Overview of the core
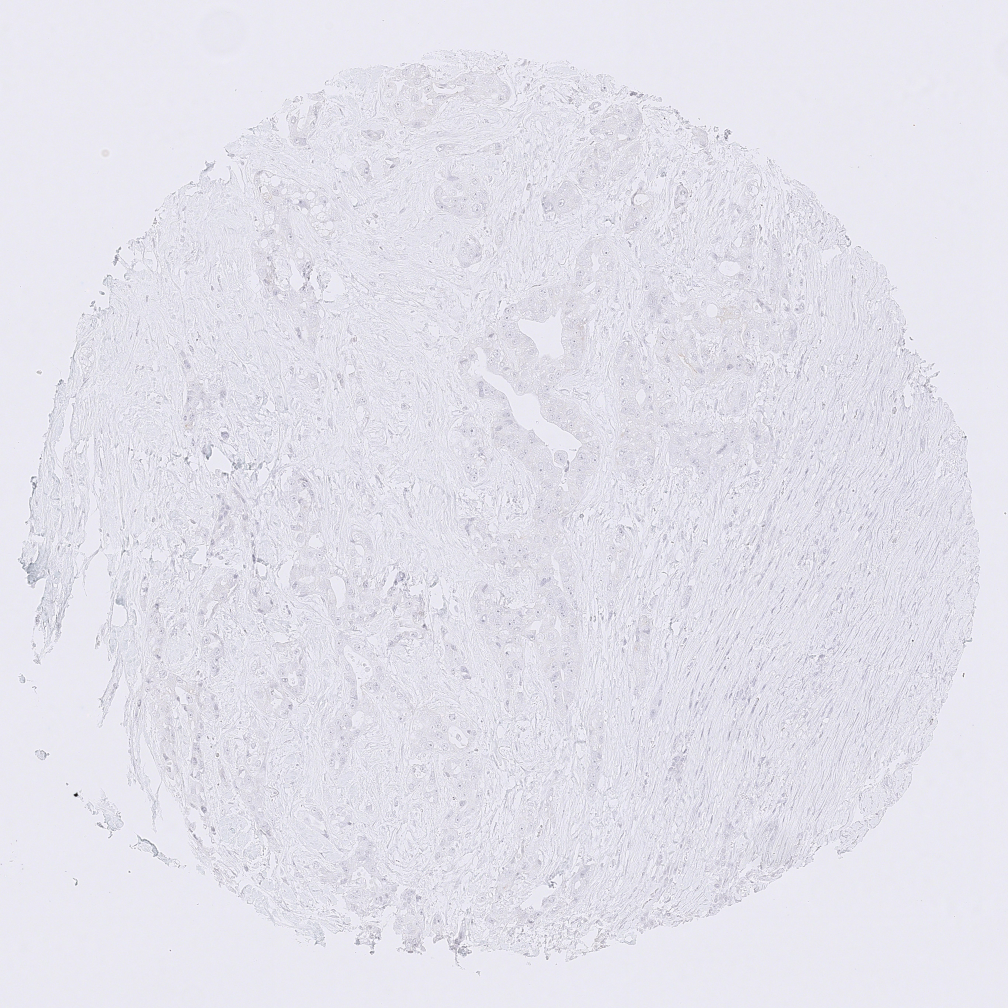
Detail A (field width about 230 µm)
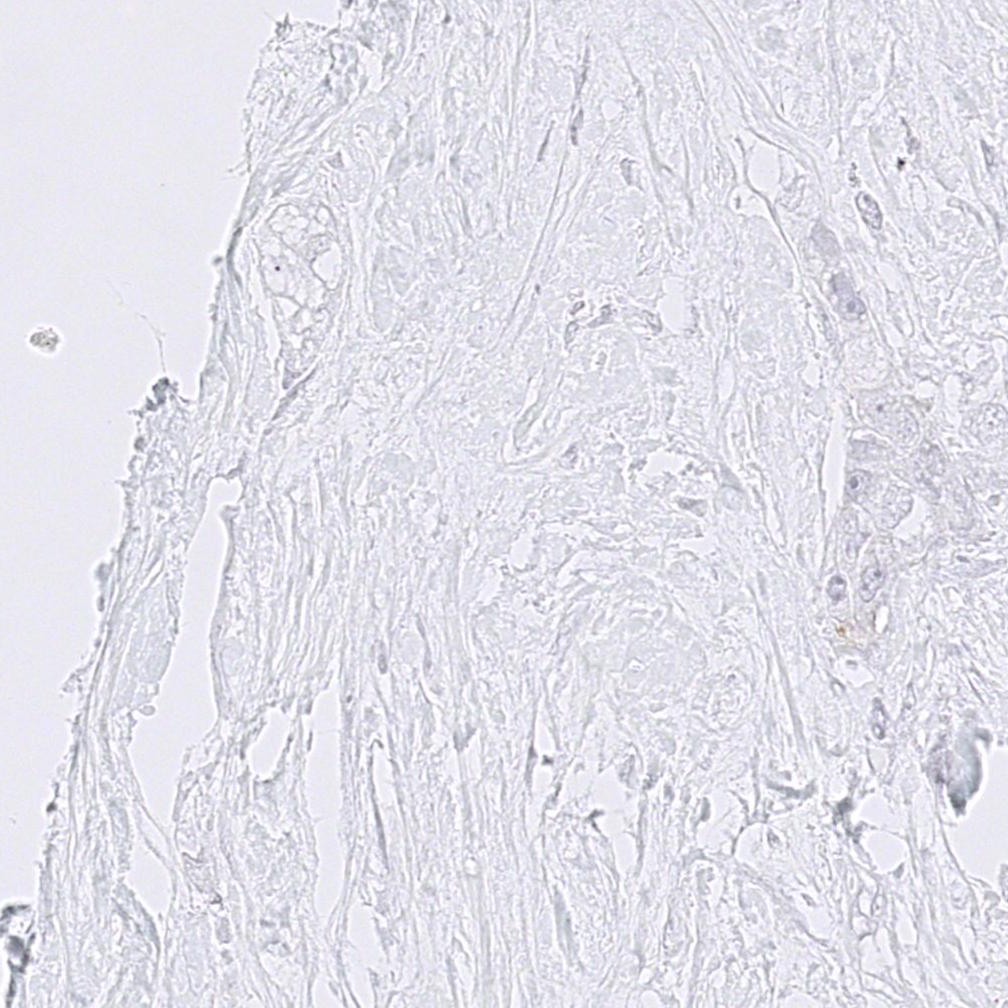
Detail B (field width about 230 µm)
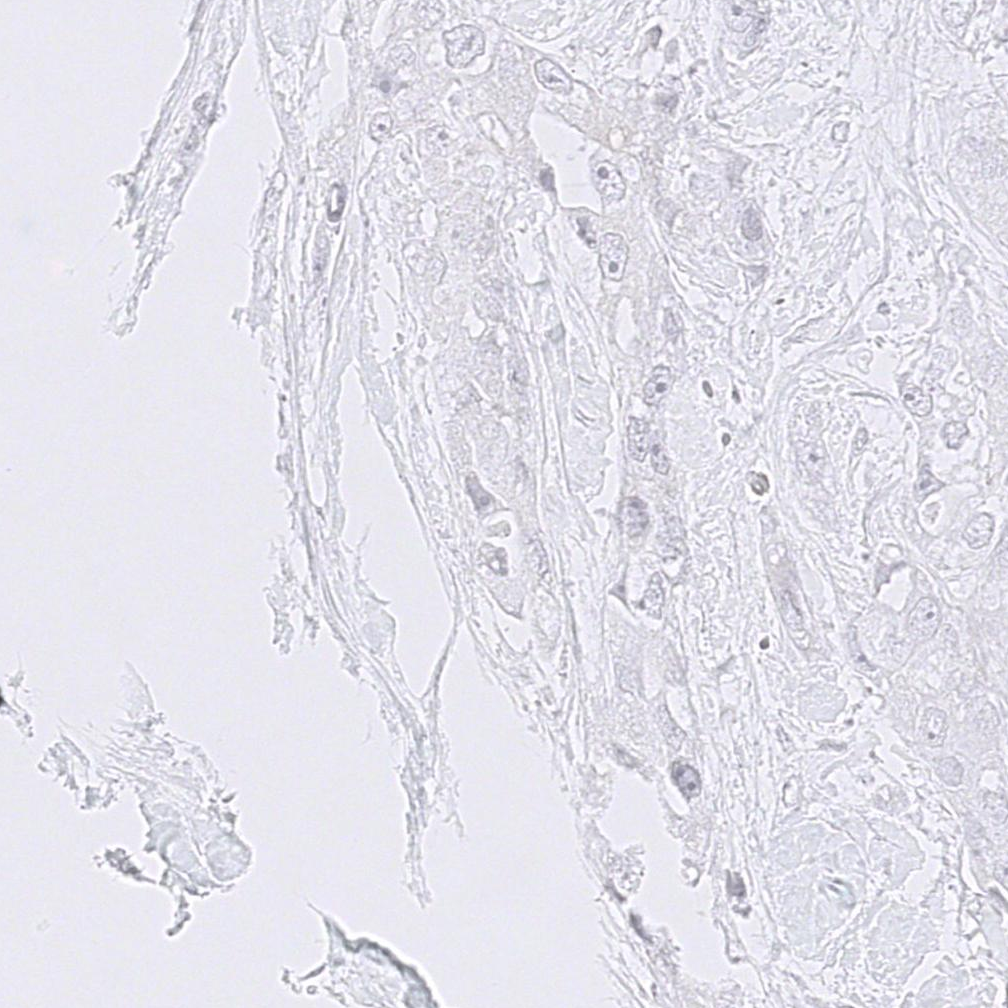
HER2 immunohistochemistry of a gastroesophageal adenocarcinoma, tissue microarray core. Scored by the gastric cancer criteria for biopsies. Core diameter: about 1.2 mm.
IHC score: 0 (negative).